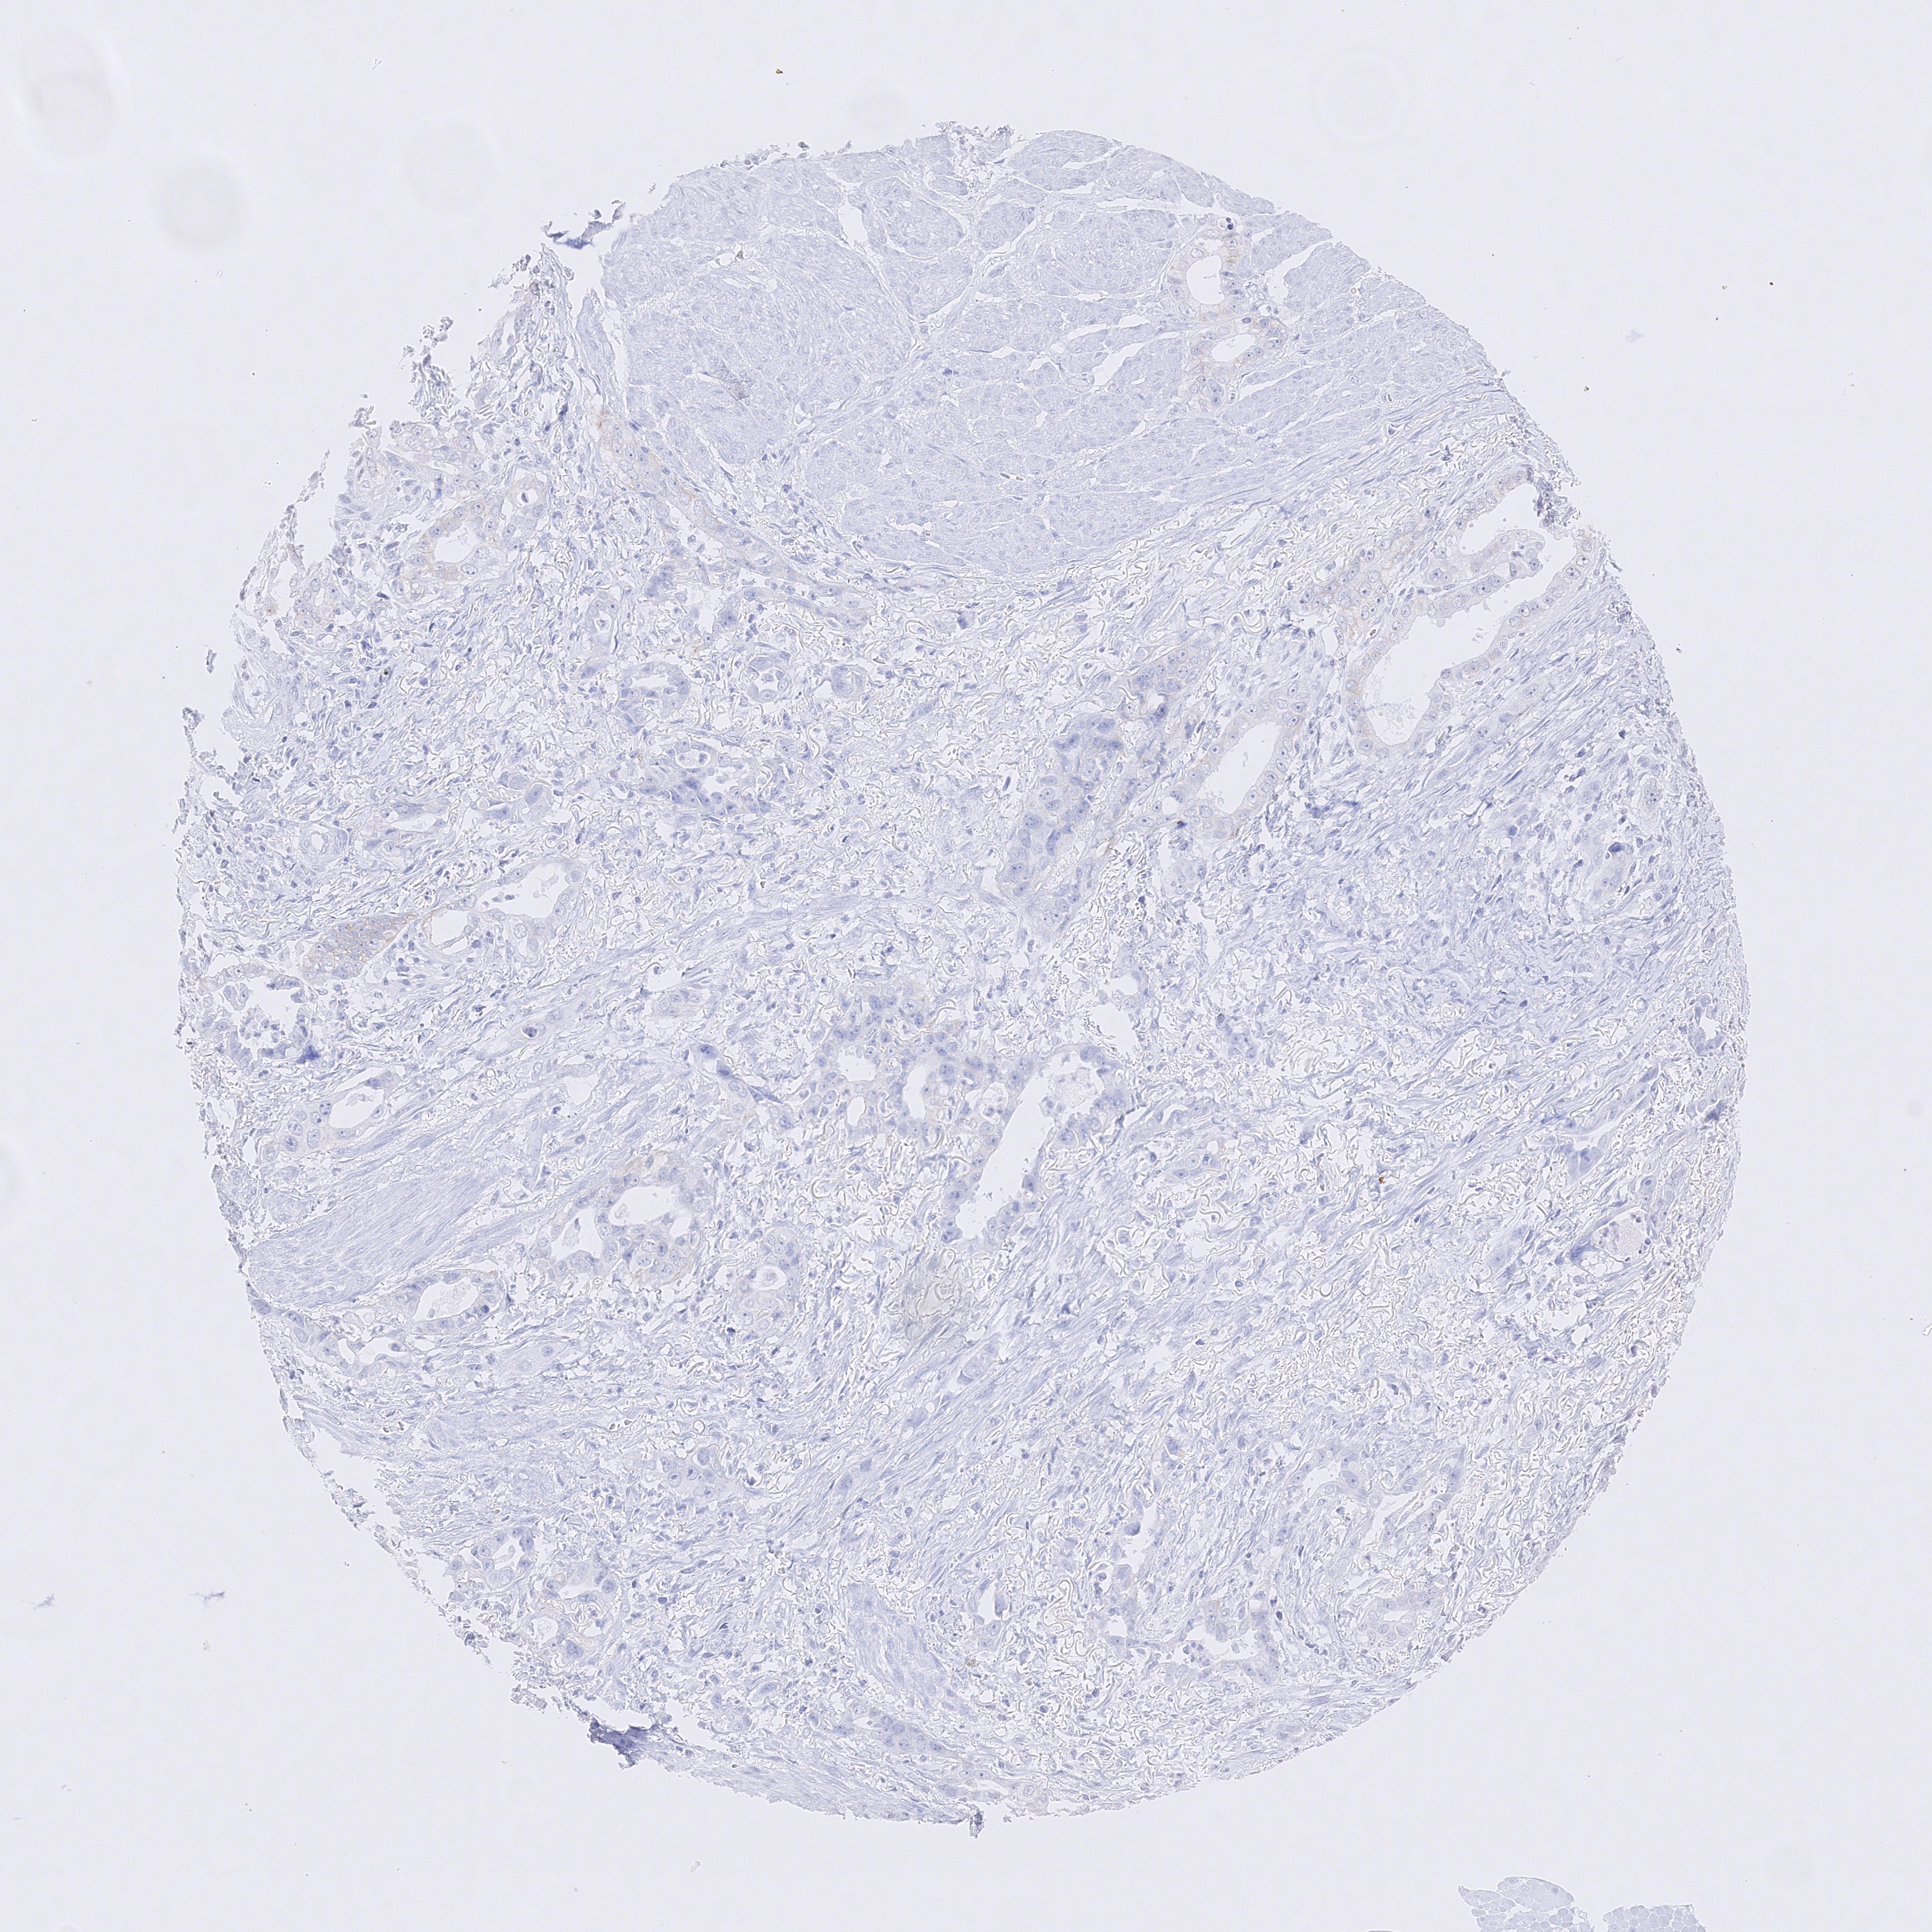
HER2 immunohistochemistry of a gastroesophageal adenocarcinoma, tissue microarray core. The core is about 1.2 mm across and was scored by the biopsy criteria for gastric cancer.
{"her2_ihc_score": "0", "interpretation": "negative"}